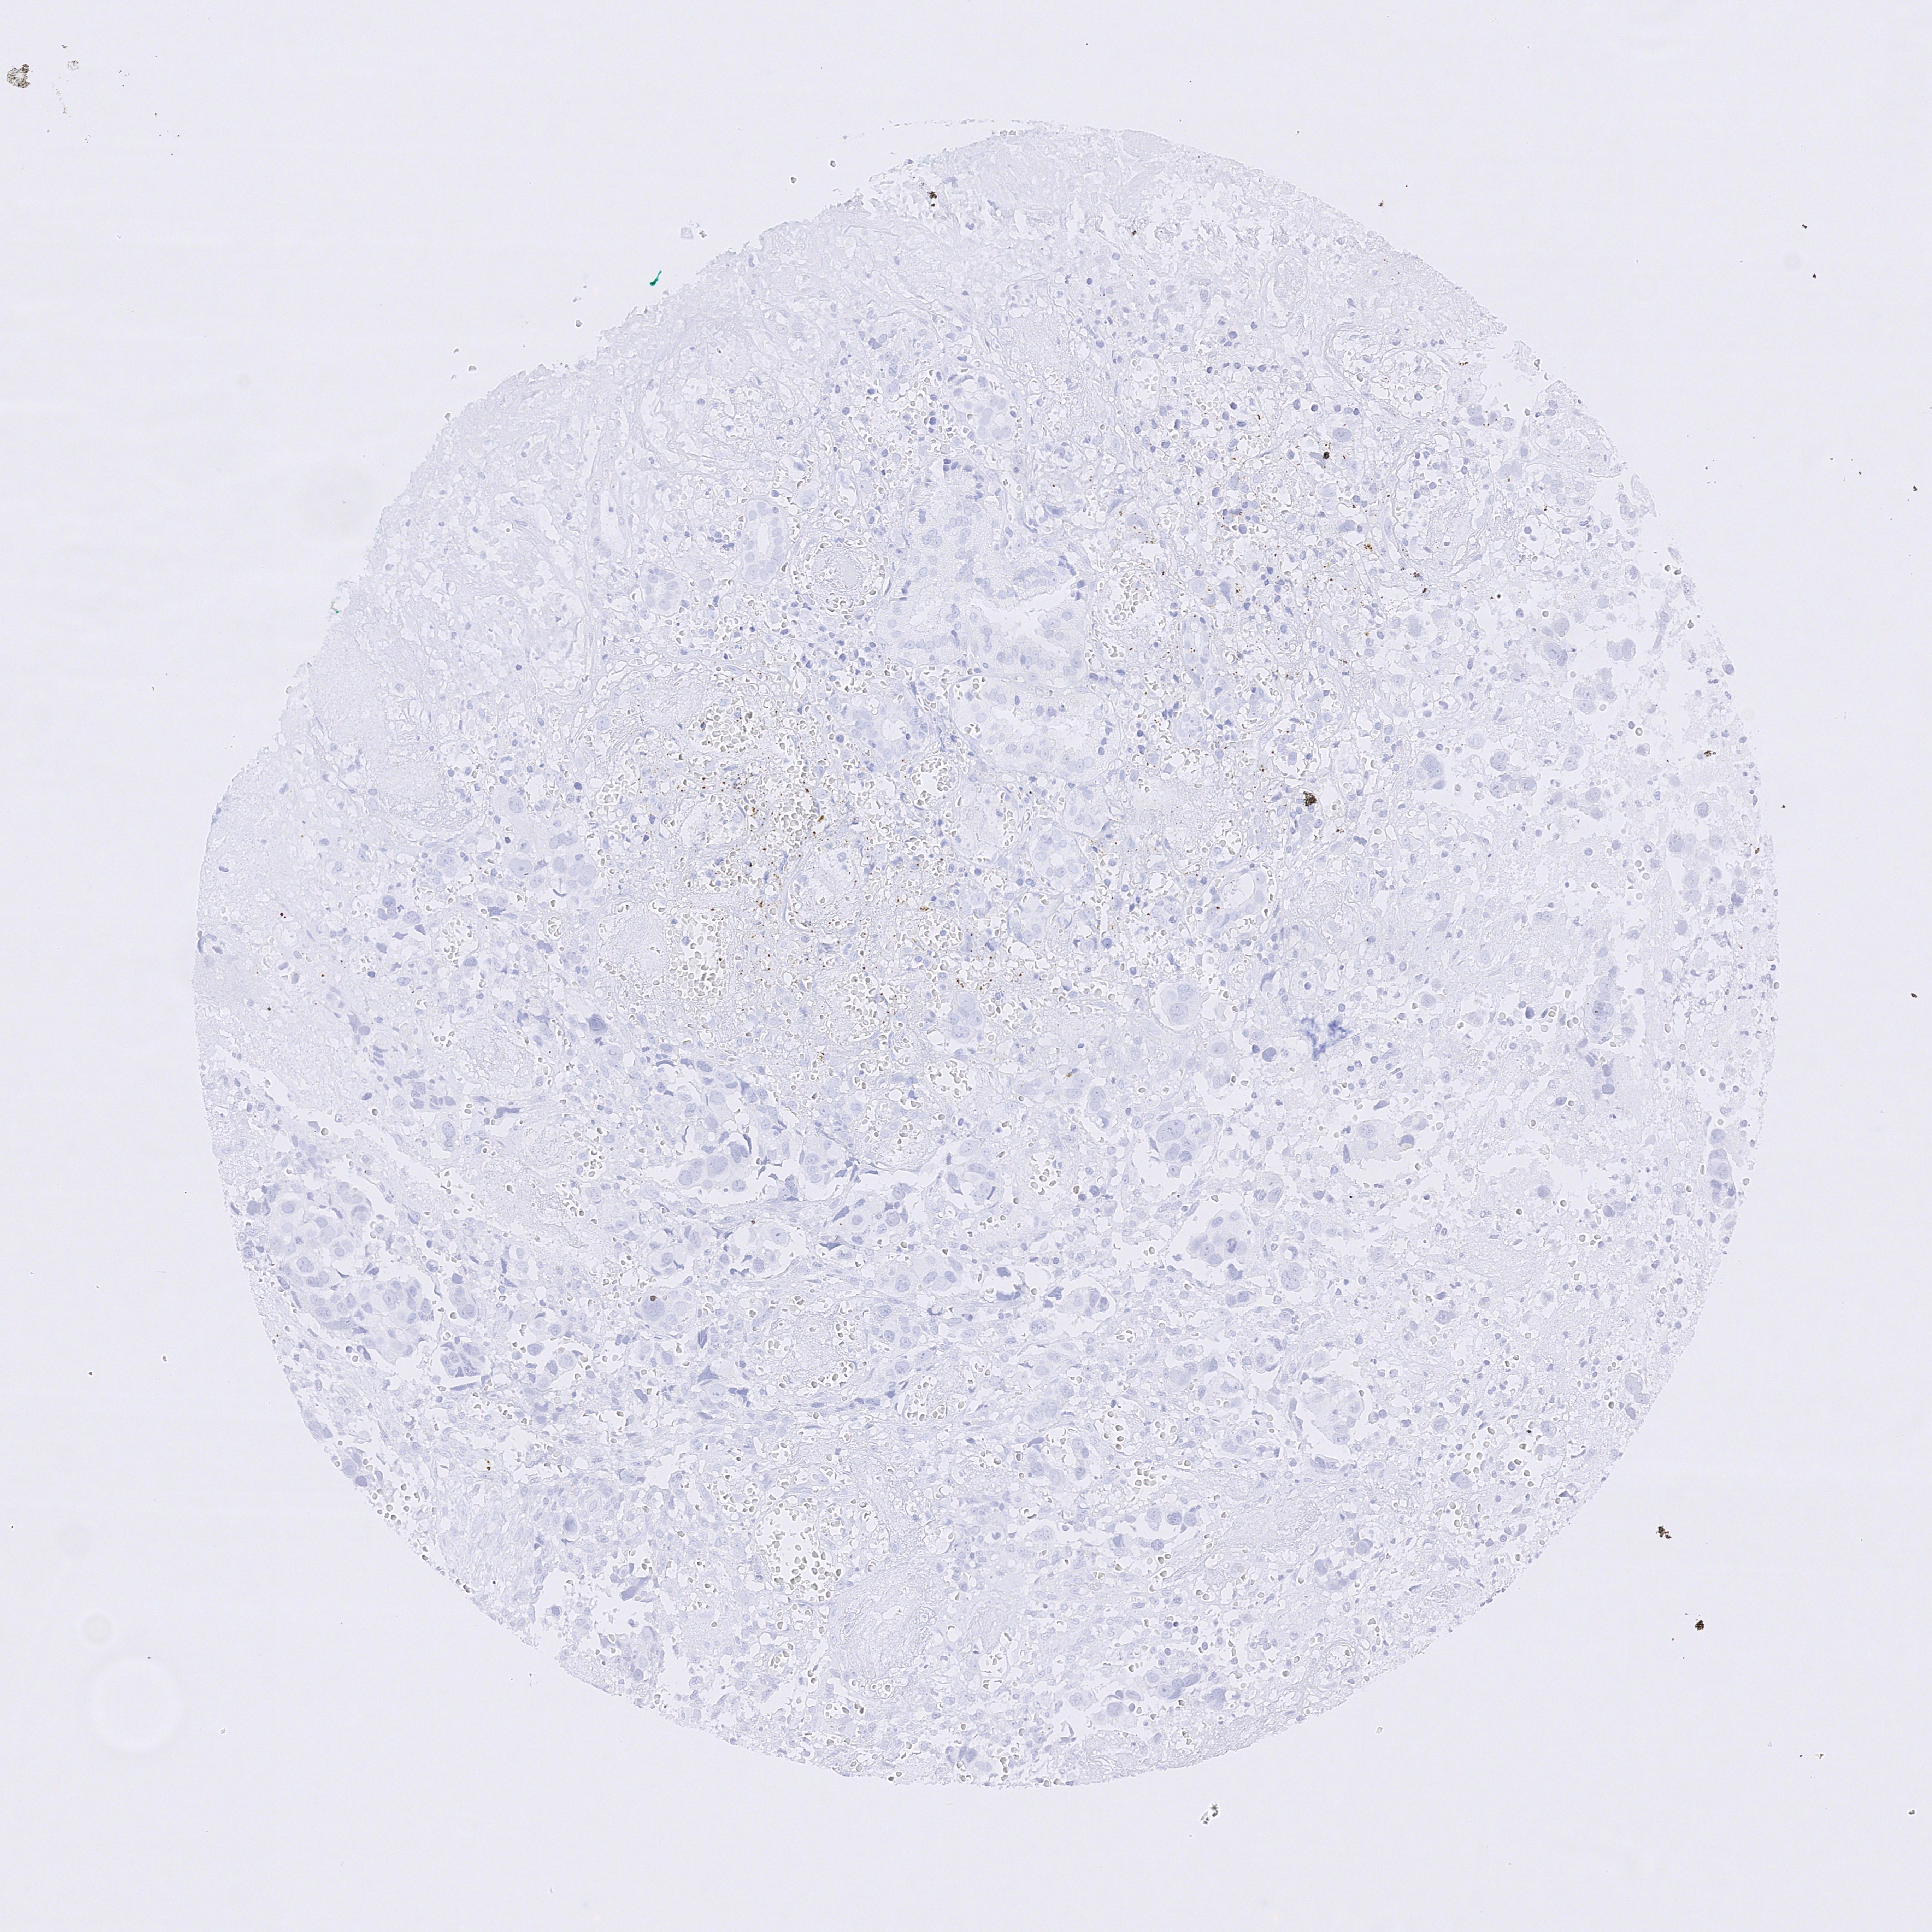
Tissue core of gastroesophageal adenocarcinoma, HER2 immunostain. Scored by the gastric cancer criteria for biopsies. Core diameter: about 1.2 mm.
IHC score: 0
Interpretation: negative